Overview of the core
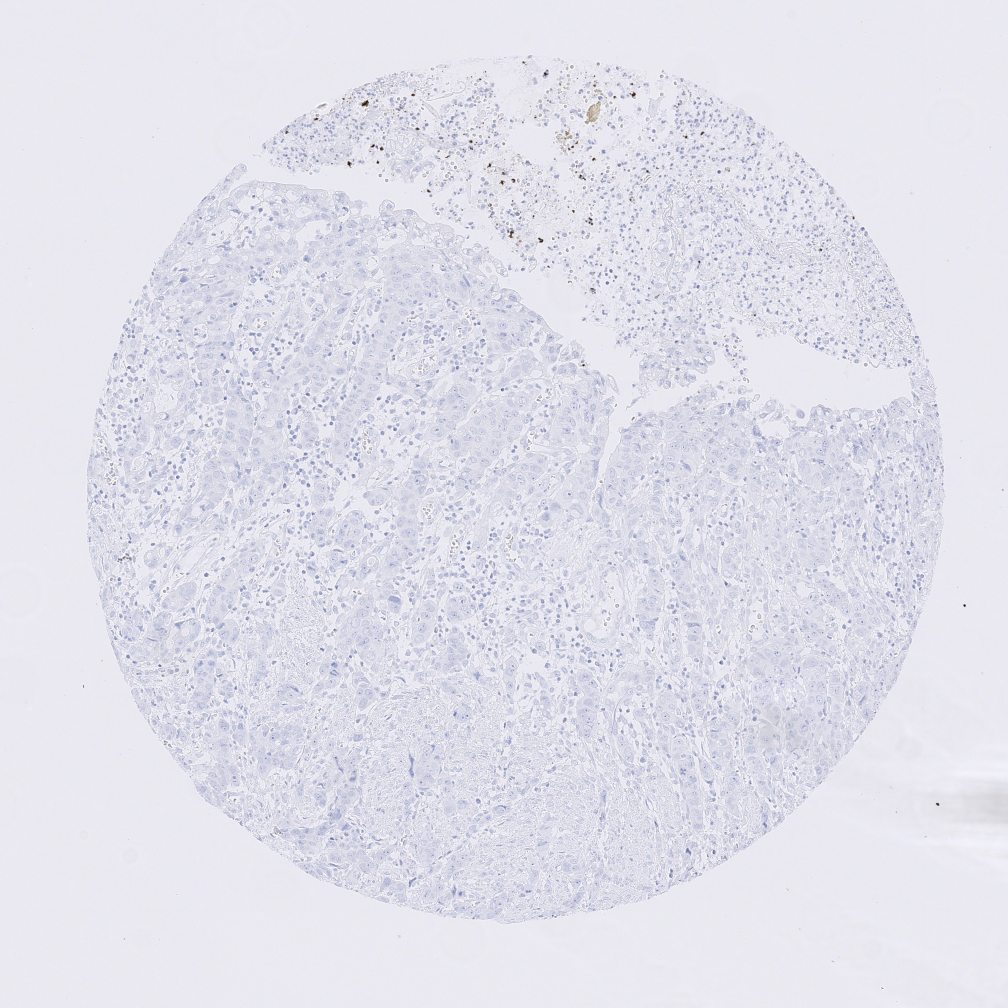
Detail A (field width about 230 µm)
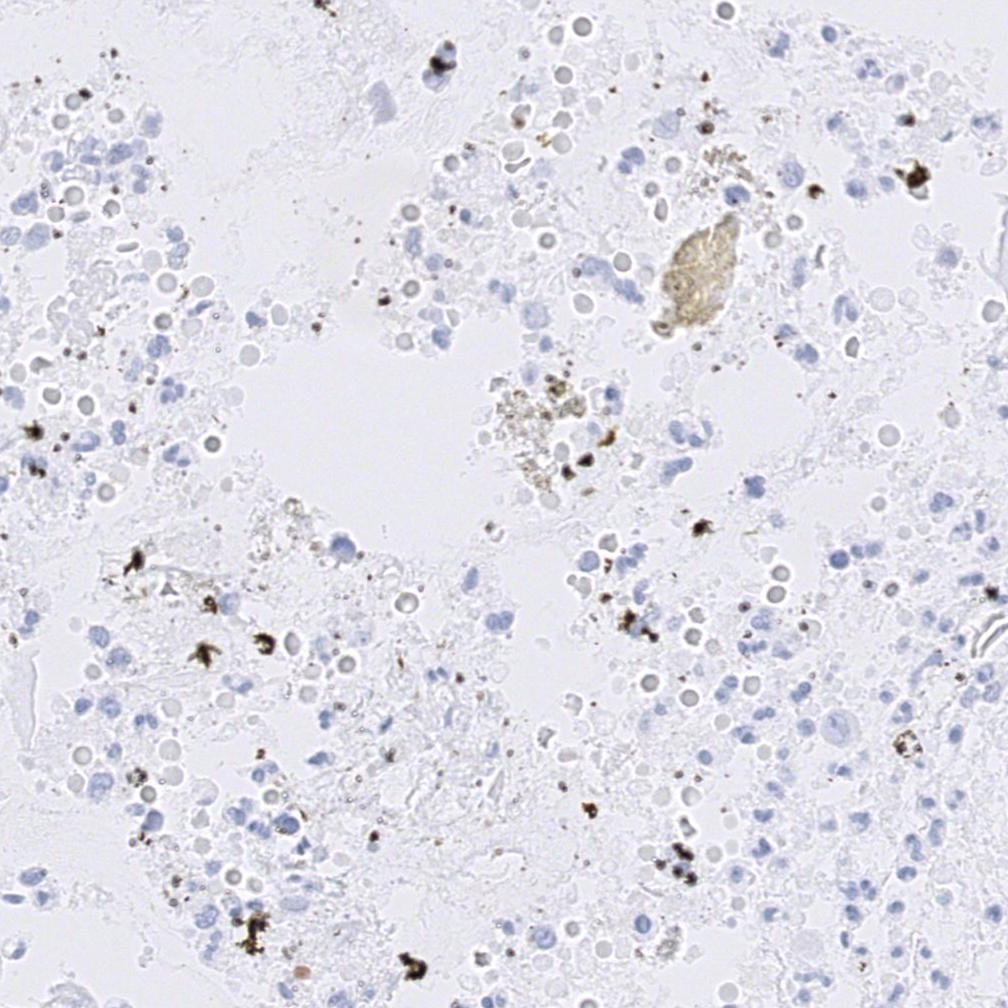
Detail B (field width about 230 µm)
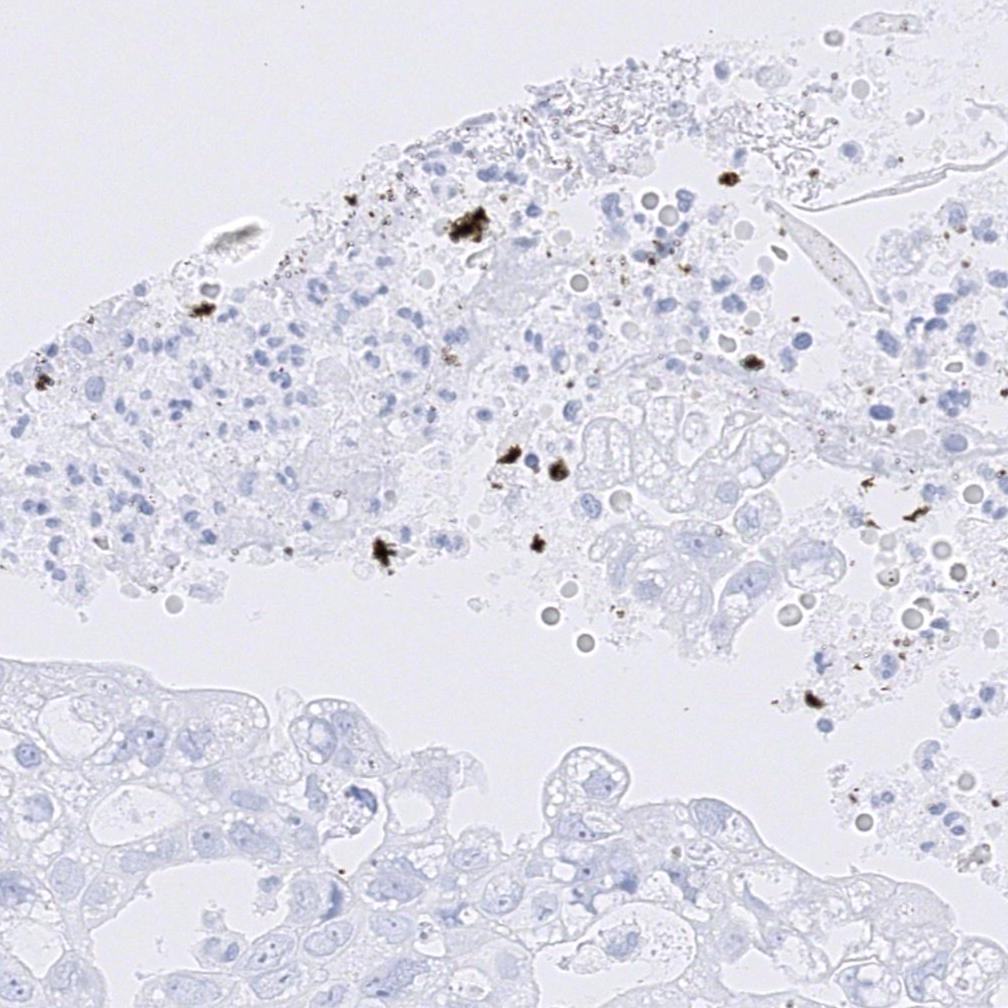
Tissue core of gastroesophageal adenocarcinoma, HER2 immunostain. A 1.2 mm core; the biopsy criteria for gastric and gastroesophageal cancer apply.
HER2 IHC score 0, negative.